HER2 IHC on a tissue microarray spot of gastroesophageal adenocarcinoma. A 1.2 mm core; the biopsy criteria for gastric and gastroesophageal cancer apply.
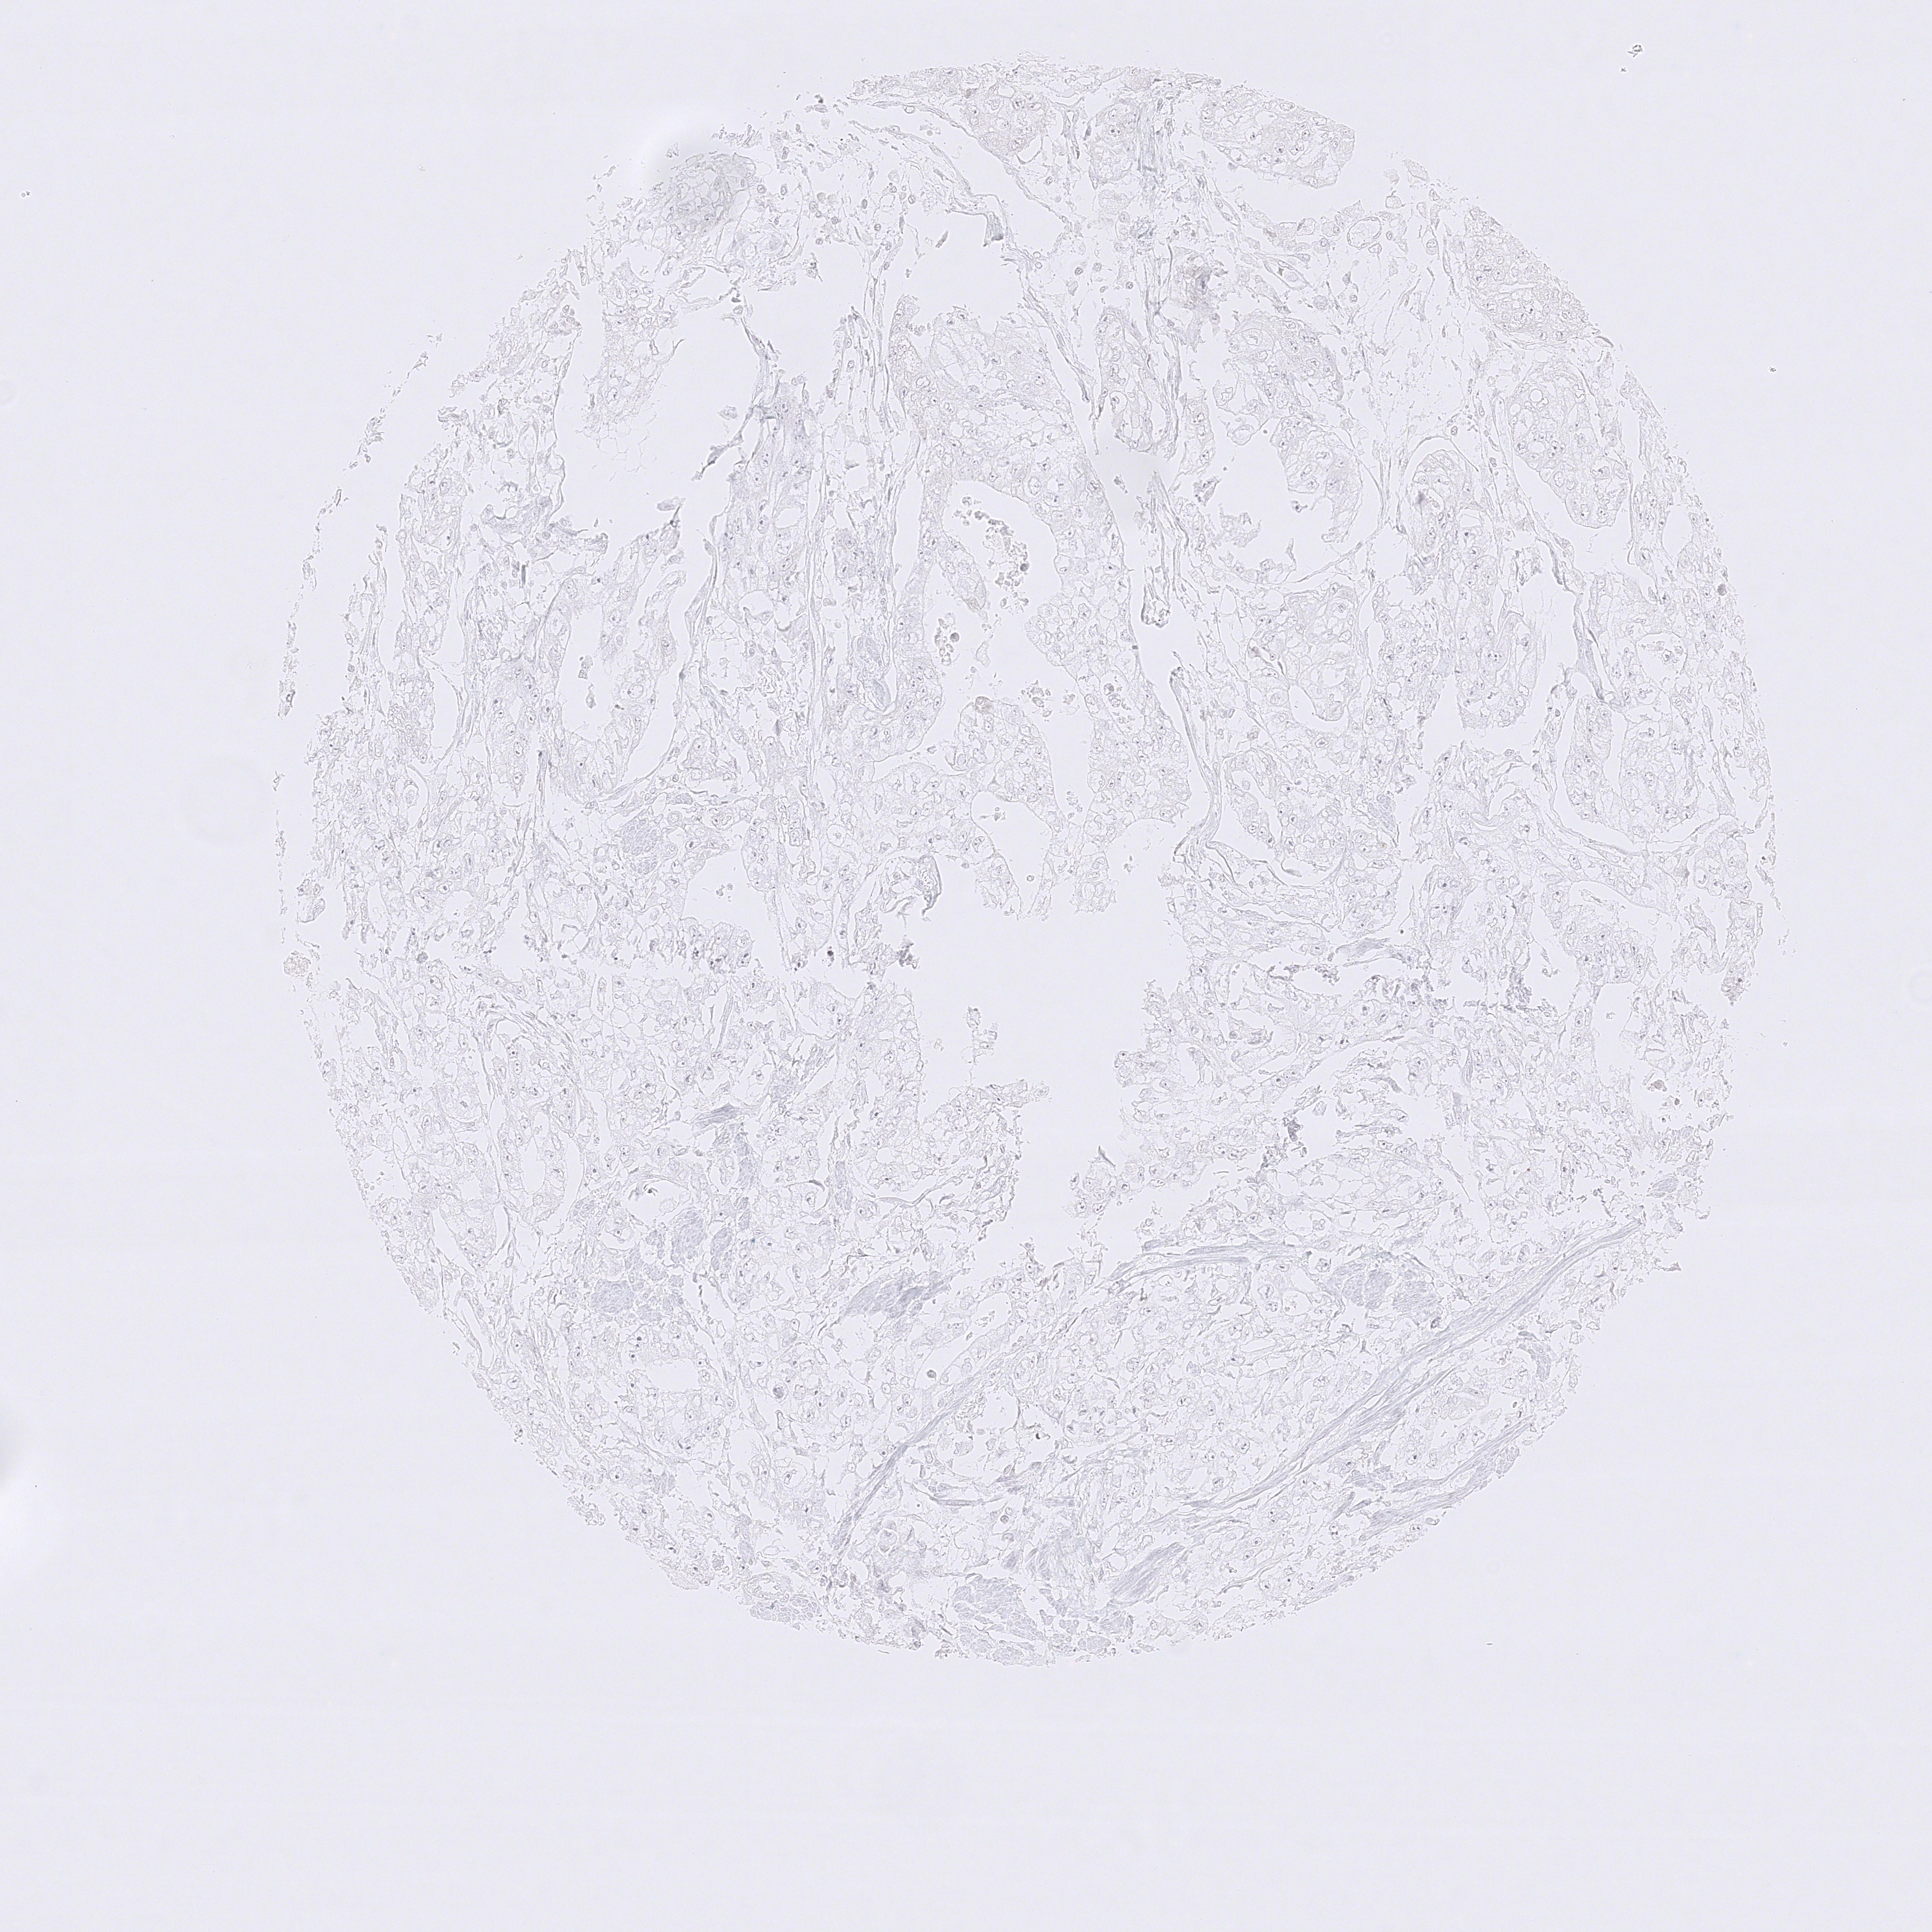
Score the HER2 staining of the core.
Score 0, which is negative.